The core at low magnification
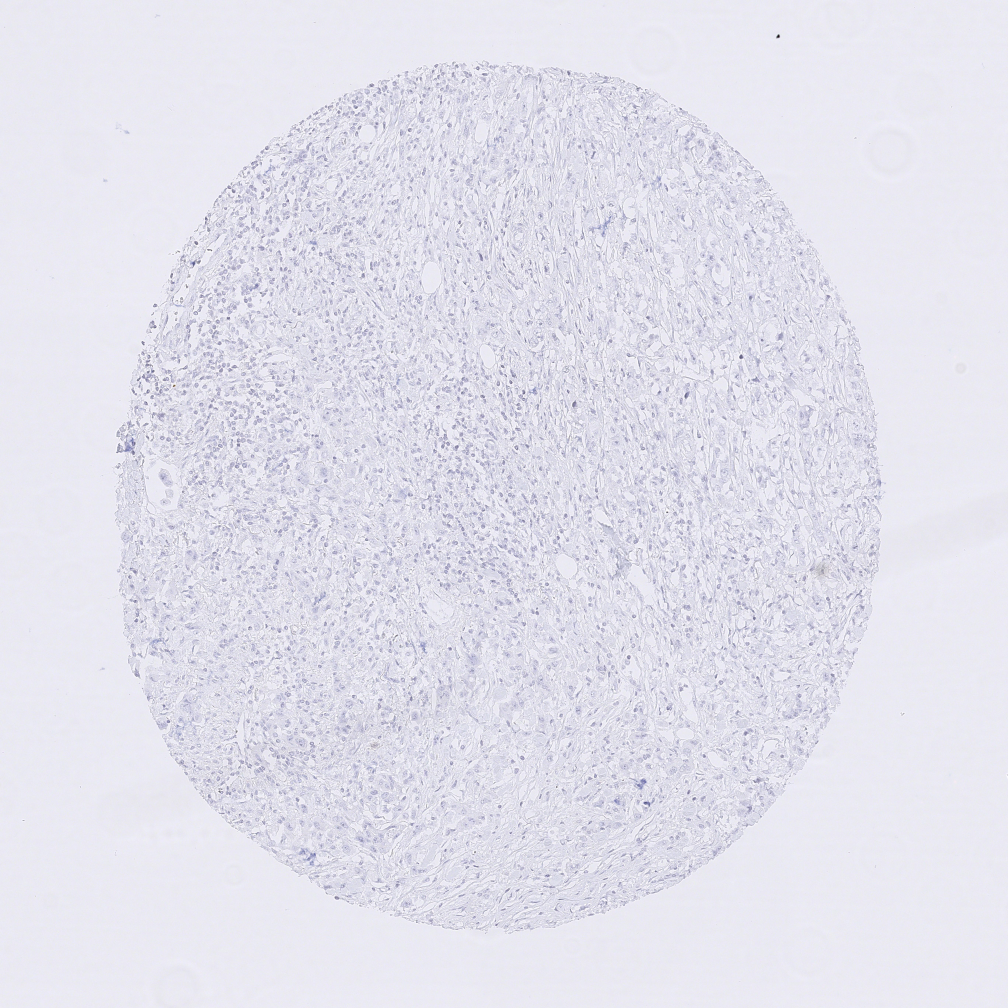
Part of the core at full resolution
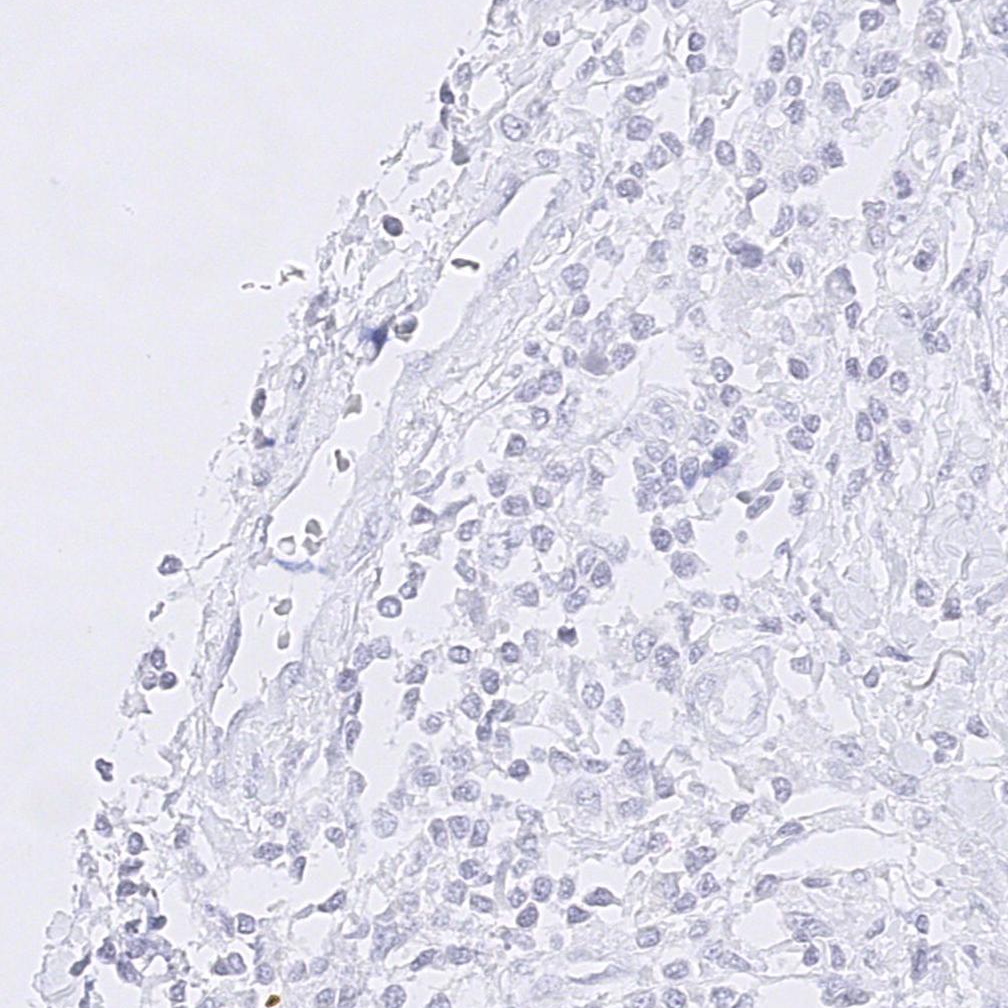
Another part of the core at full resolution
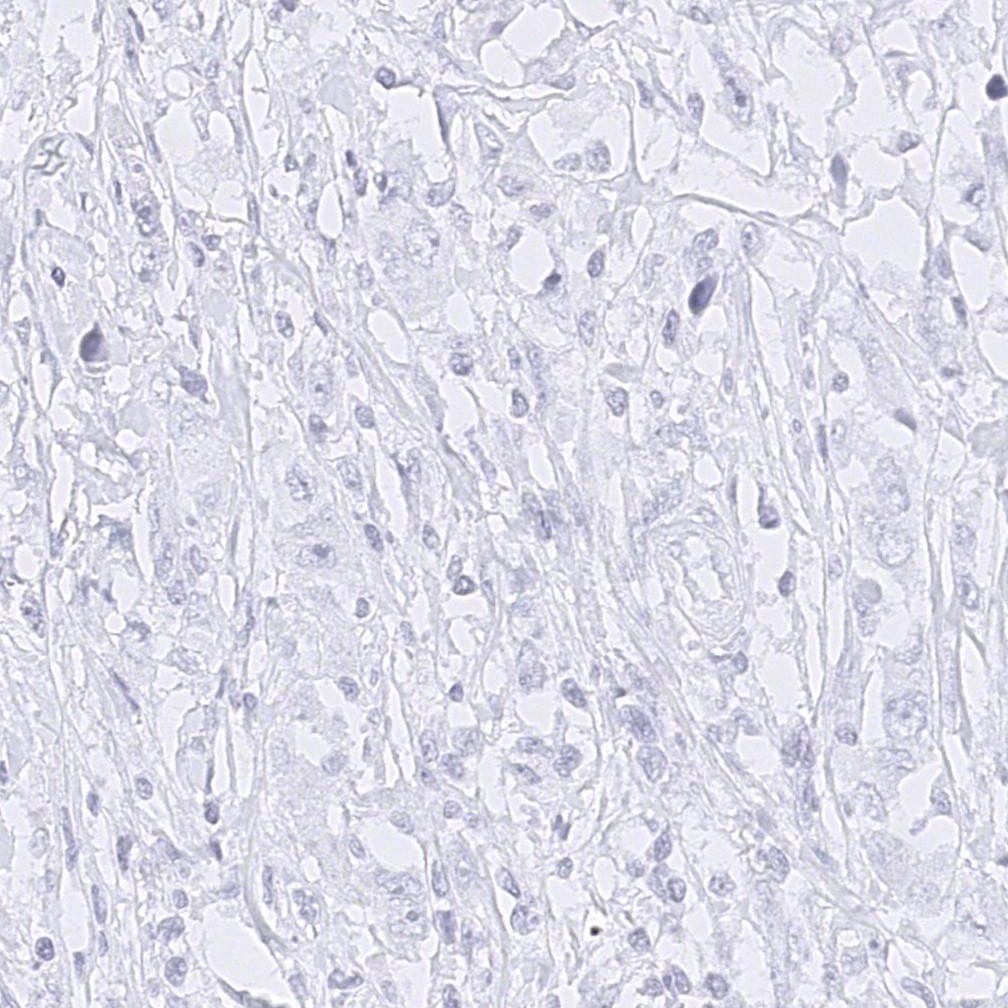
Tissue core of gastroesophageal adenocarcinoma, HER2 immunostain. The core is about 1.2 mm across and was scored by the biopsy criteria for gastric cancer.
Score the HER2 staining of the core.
HER2 score: 0, negative. This score means no membrane staining, or staining in fewer than 5 tumor cells.